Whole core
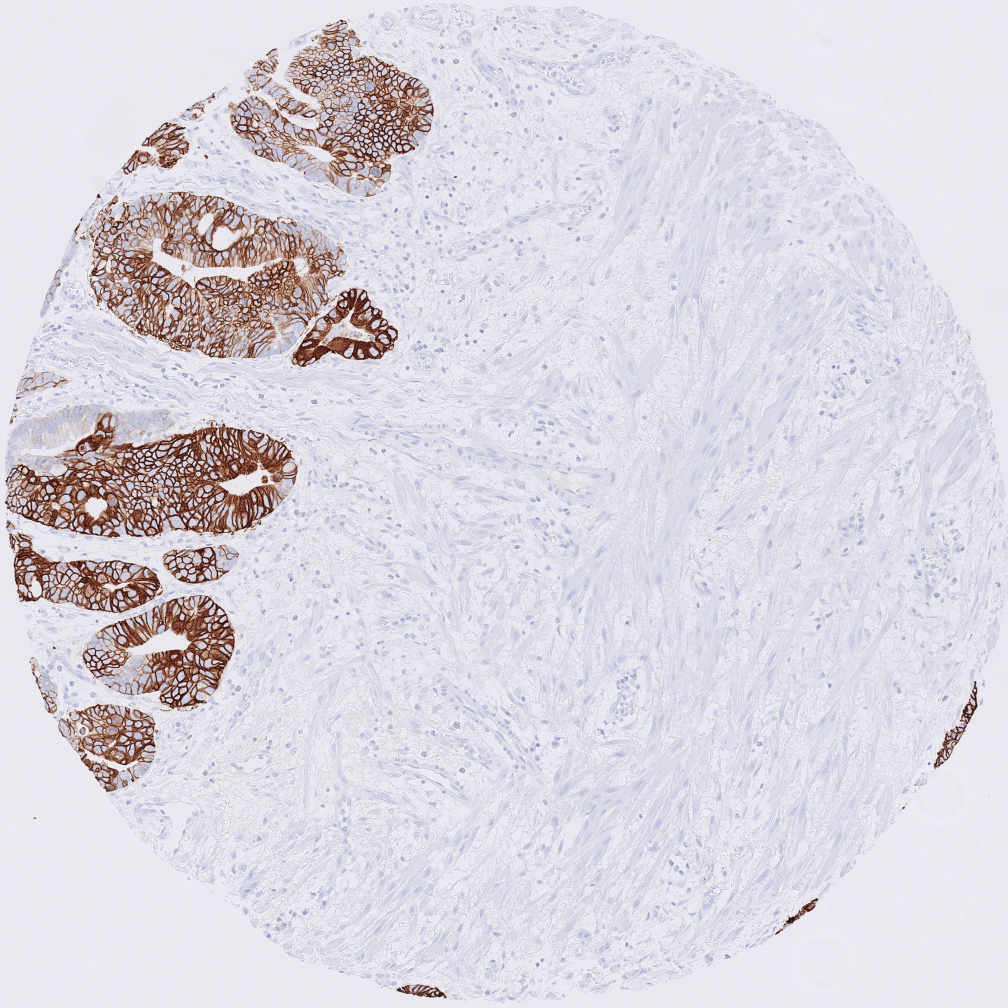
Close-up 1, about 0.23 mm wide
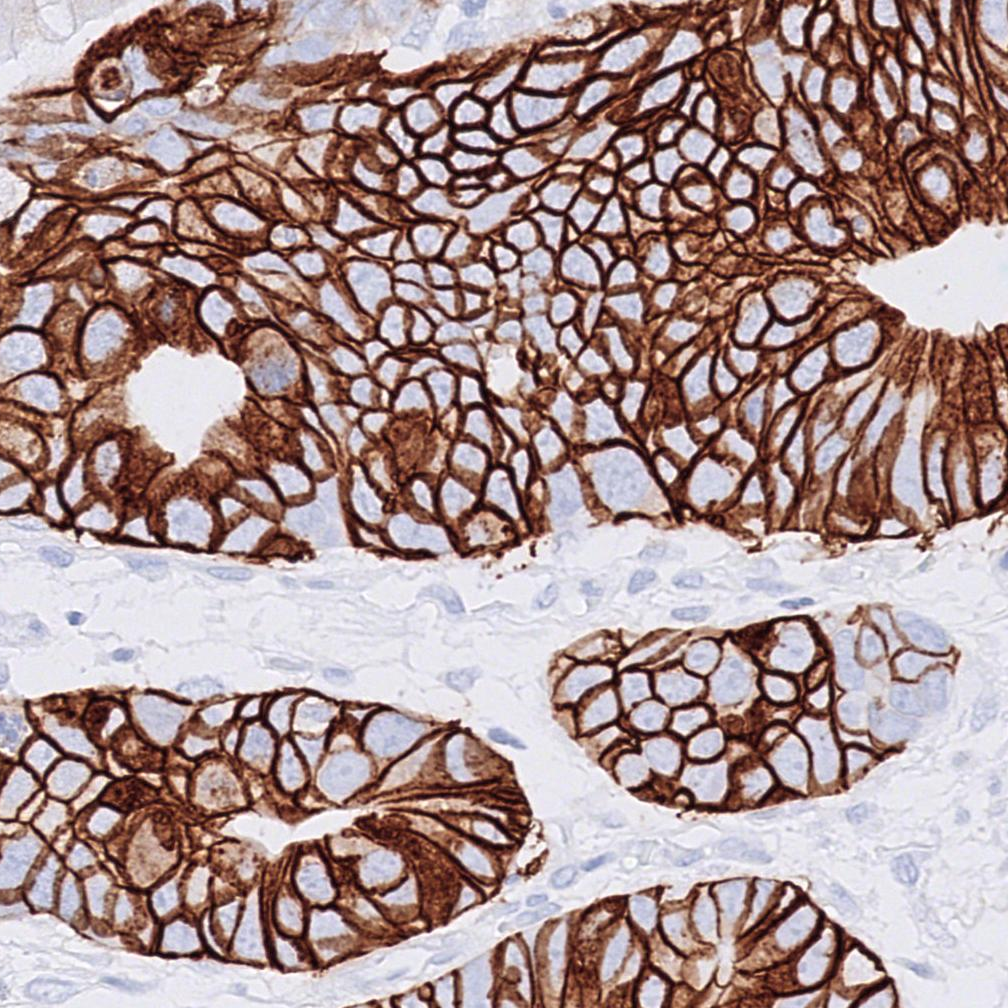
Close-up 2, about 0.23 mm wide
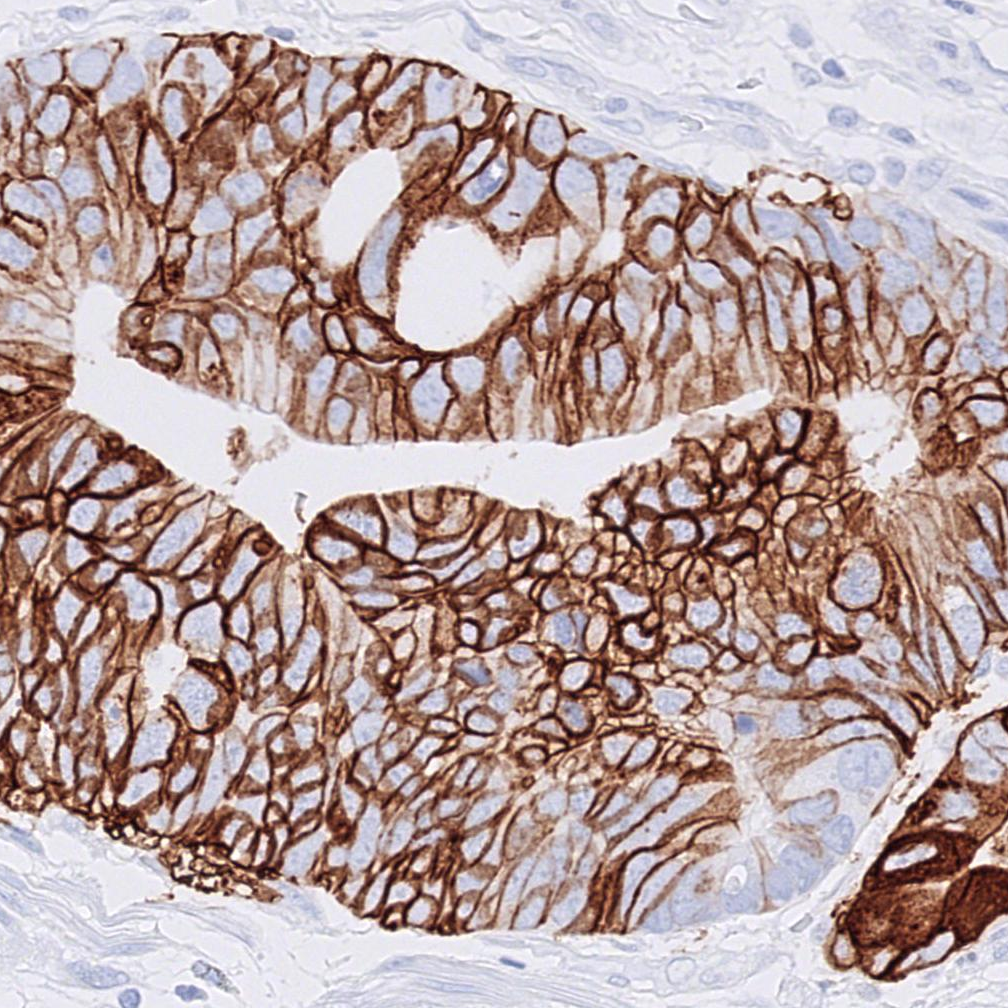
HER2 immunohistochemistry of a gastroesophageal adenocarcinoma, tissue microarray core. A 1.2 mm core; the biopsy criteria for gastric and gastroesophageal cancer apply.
HER2 score: 3+ (positive).